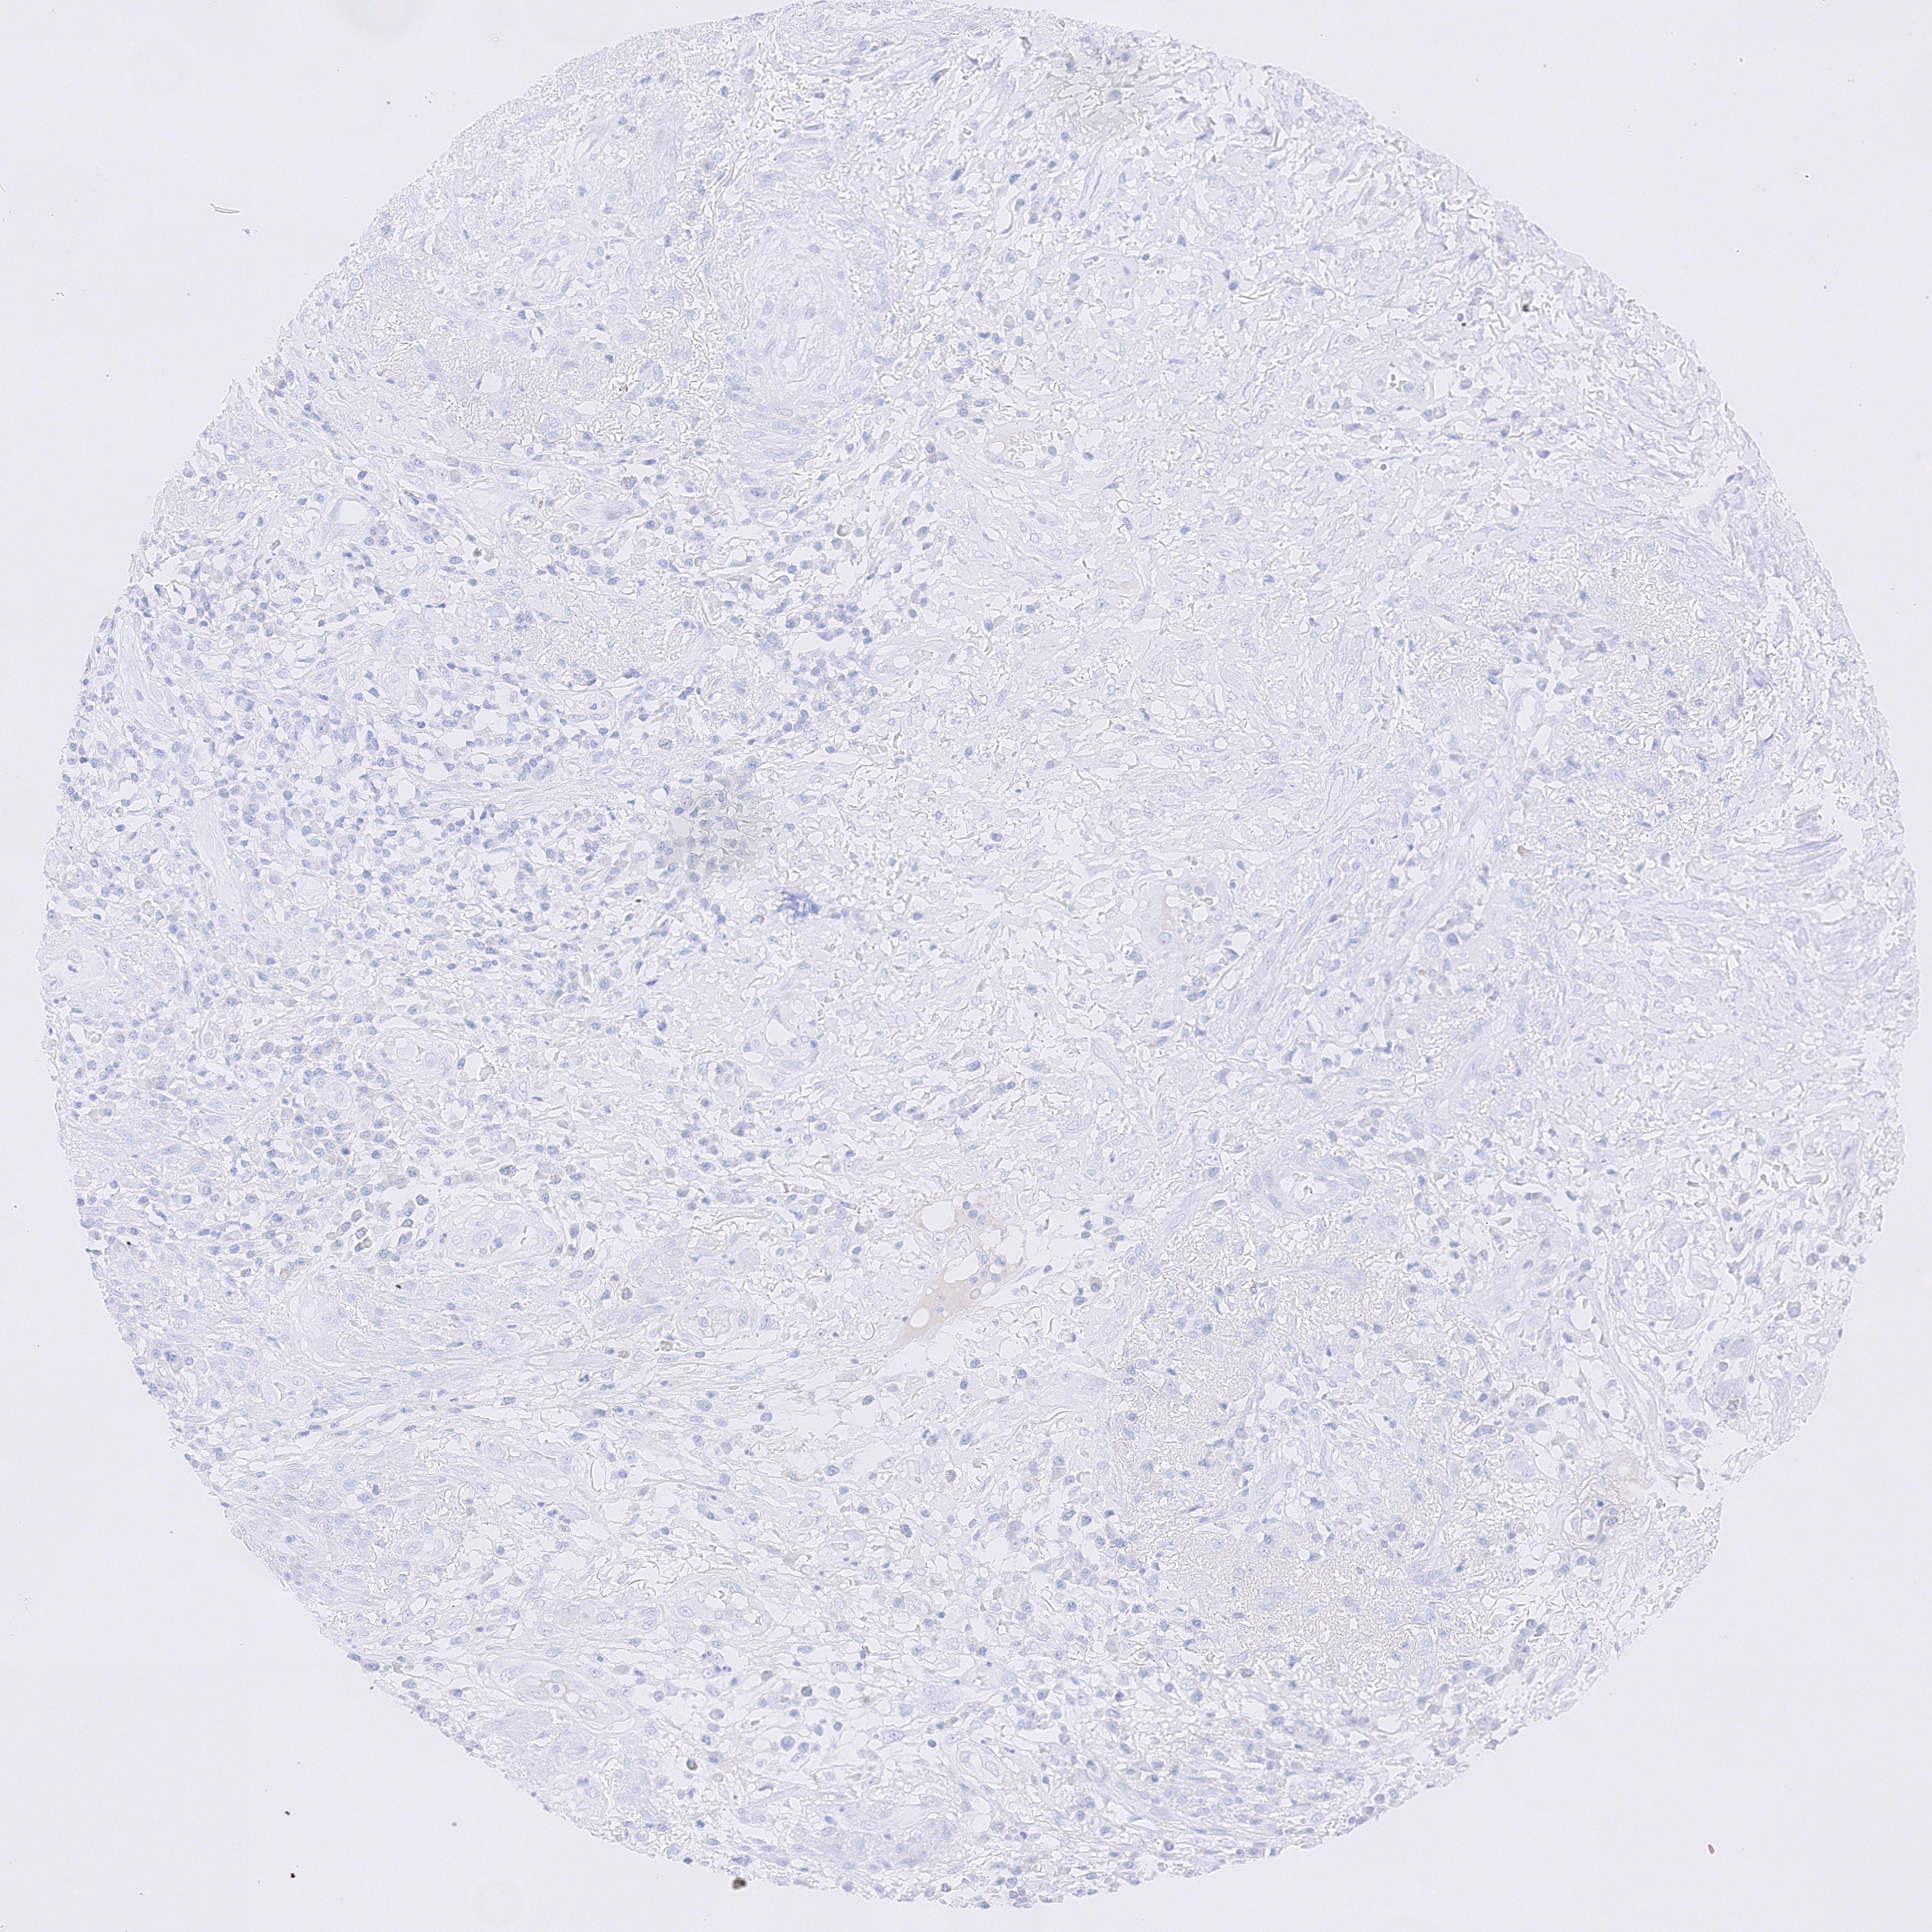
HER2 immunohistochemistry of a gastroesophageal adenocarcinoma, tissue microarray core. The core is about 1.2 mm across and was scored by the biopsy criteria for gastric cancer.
HER2 IHC score: 0 (negative).